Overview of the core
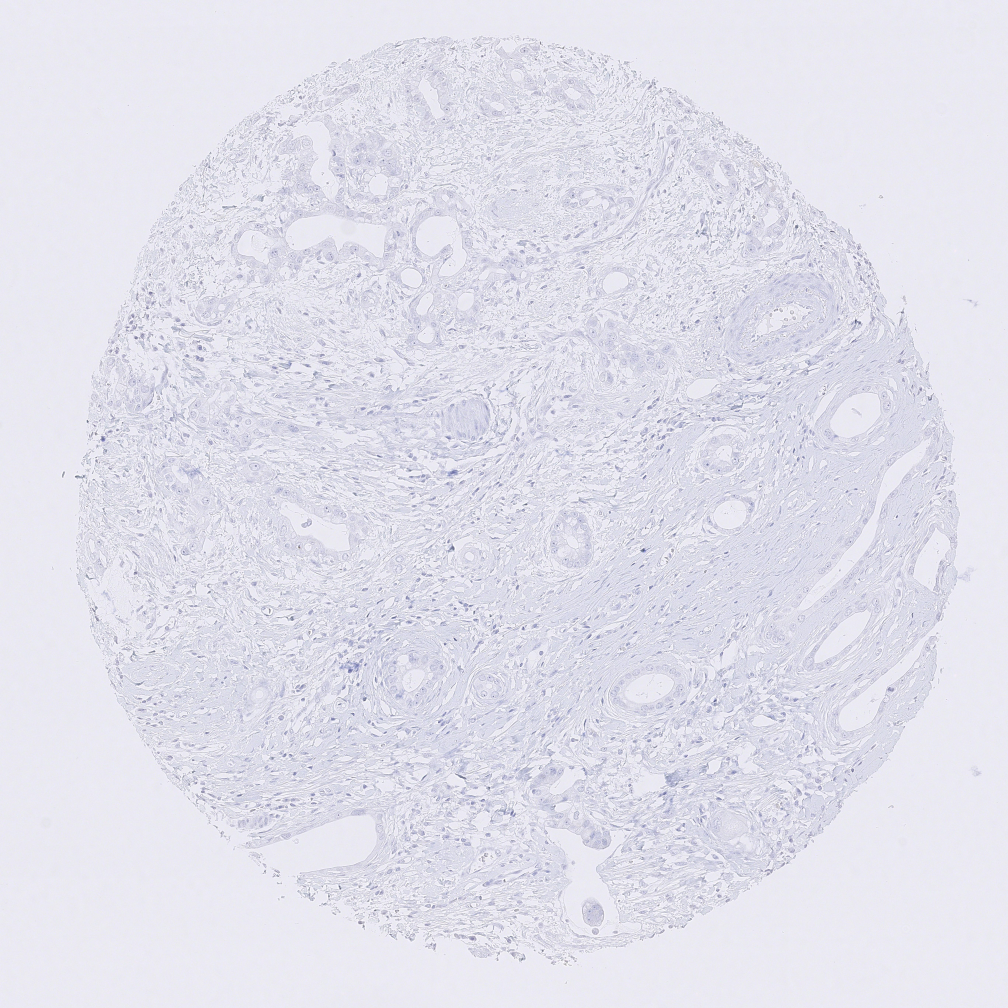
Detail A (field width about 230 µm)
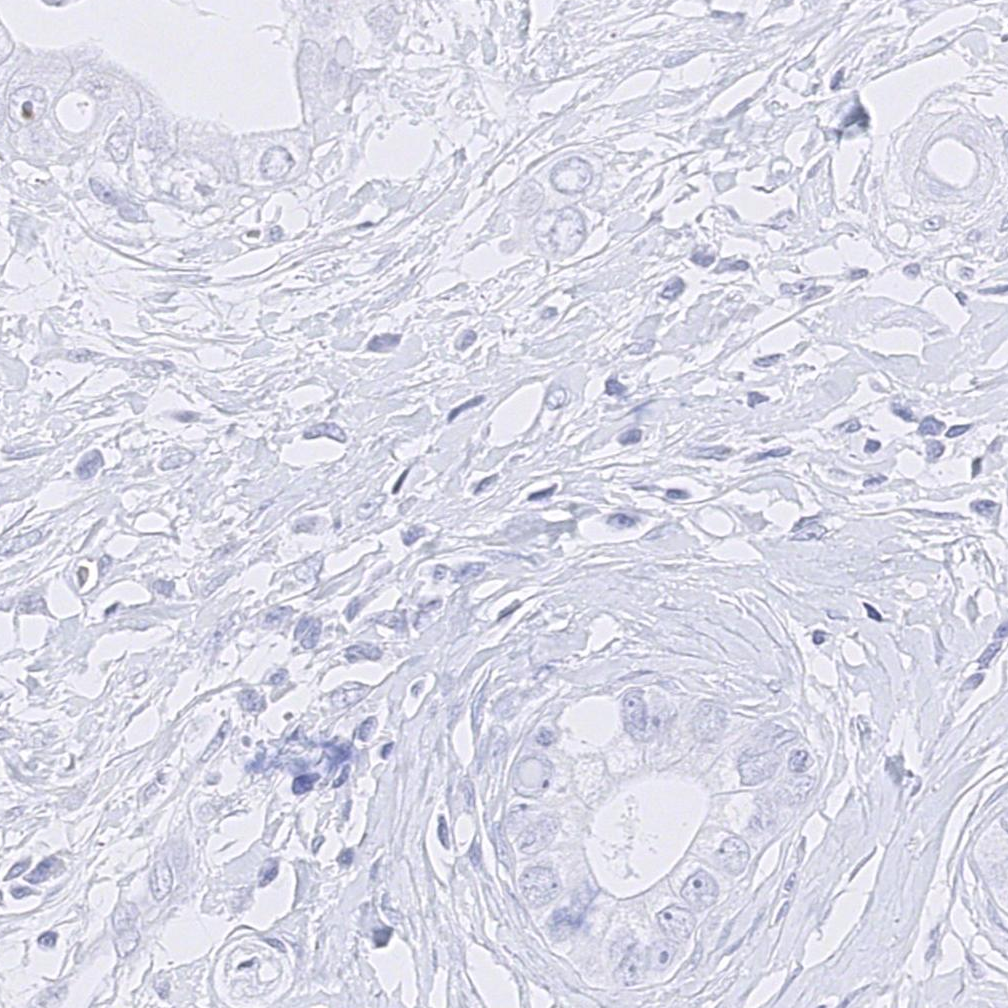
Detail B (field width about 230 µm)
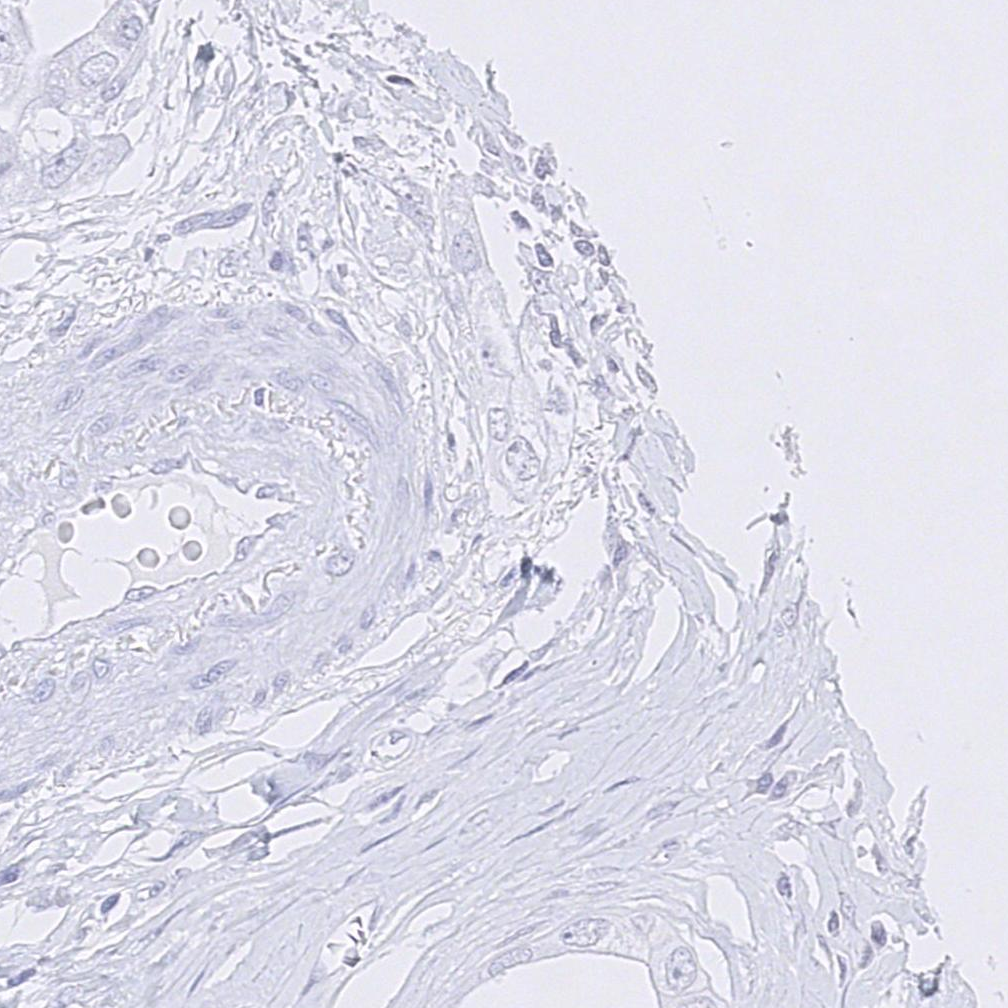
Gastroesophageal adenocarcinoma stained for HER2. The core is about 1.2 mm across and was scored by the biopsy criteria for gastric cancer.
Negative for HER2 by immunohistochemistry (score 0).